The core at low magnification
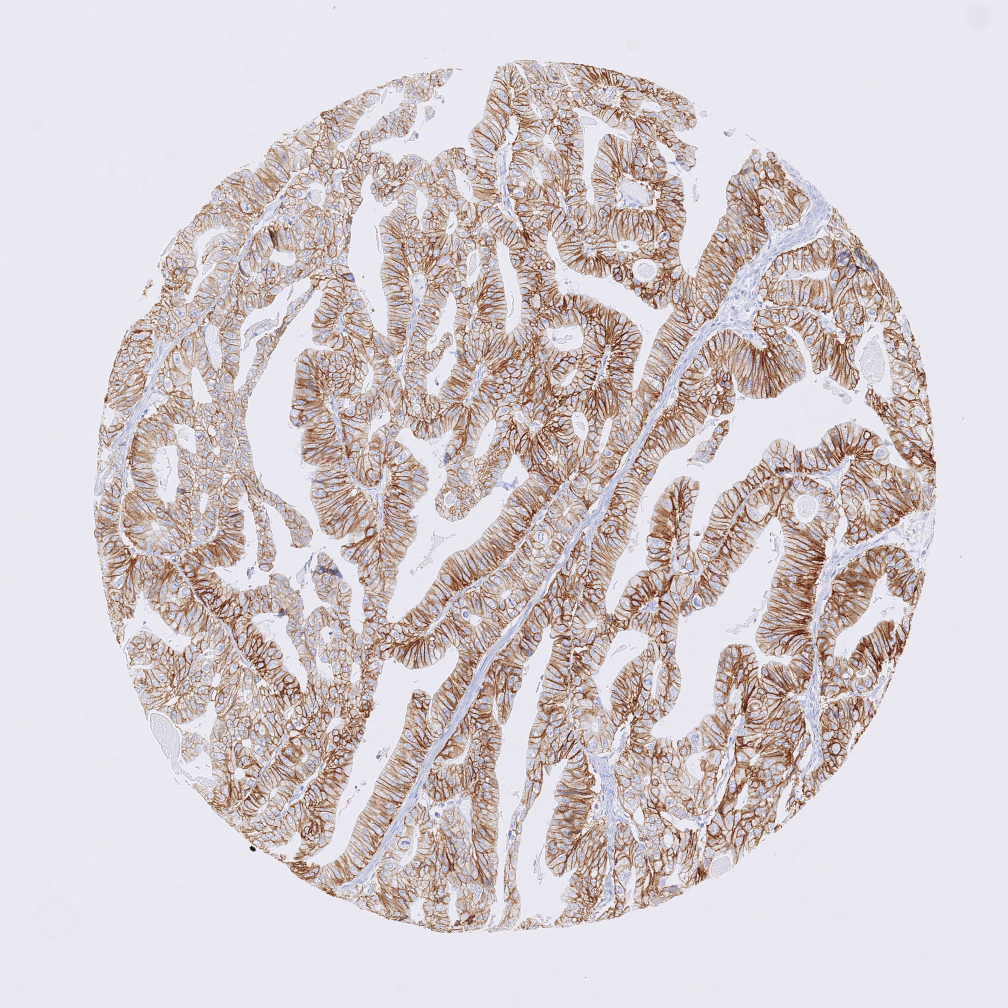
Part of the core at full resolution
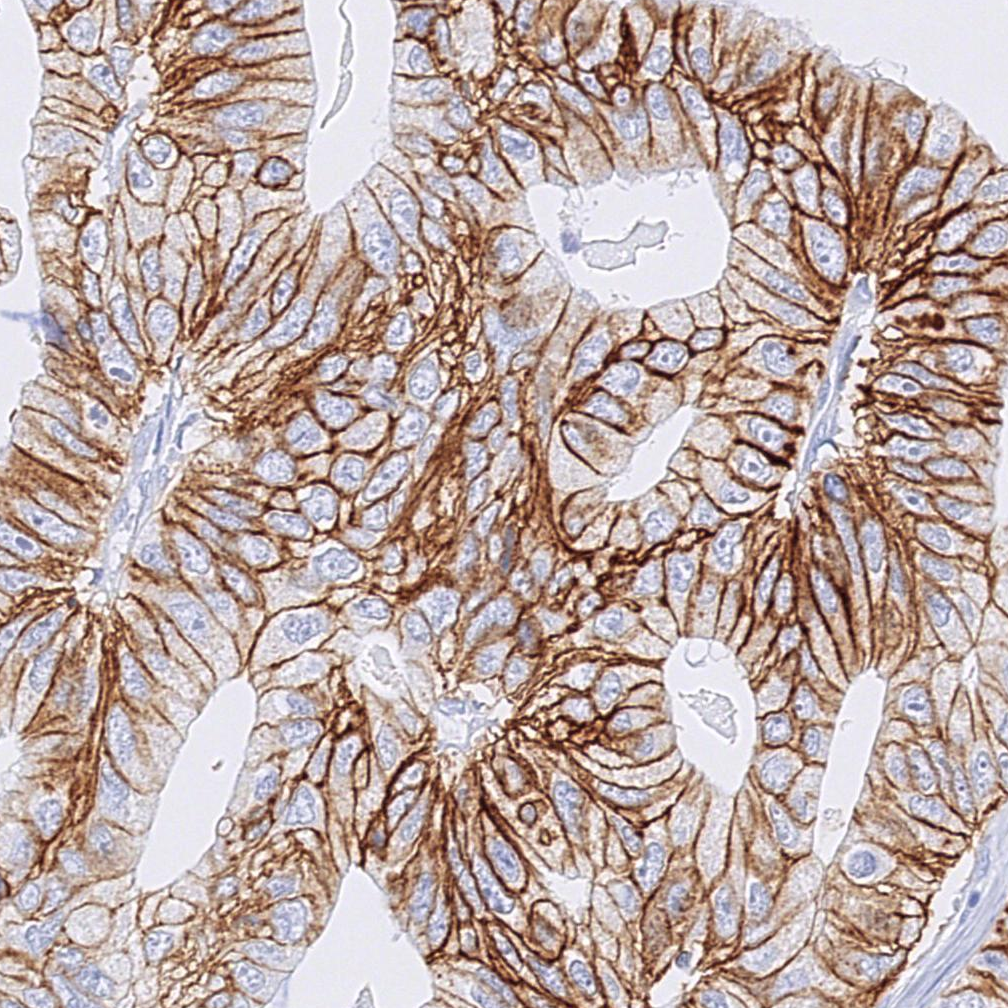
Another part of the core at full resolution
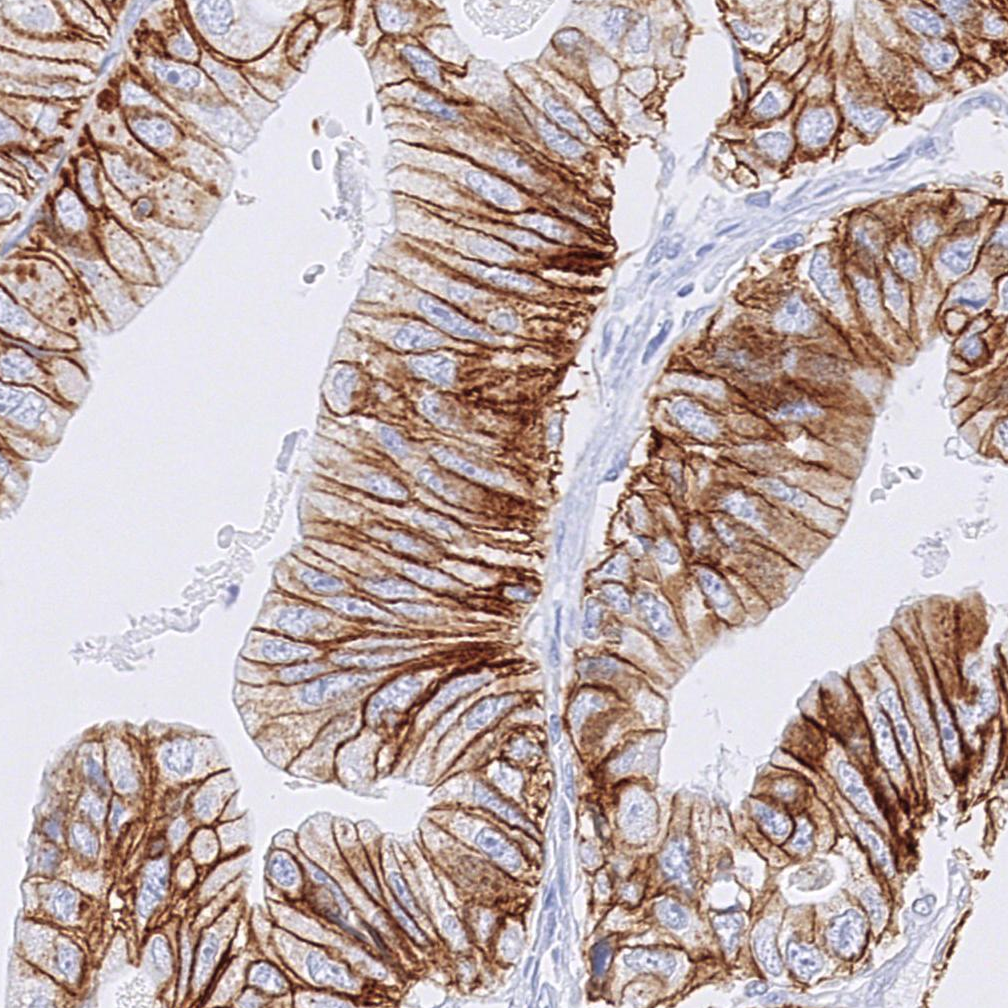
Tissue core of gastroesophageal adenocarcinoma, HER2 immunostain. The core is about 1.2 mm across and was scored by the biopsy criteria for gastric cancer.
HER2 score: 3+
Interpretation: positive